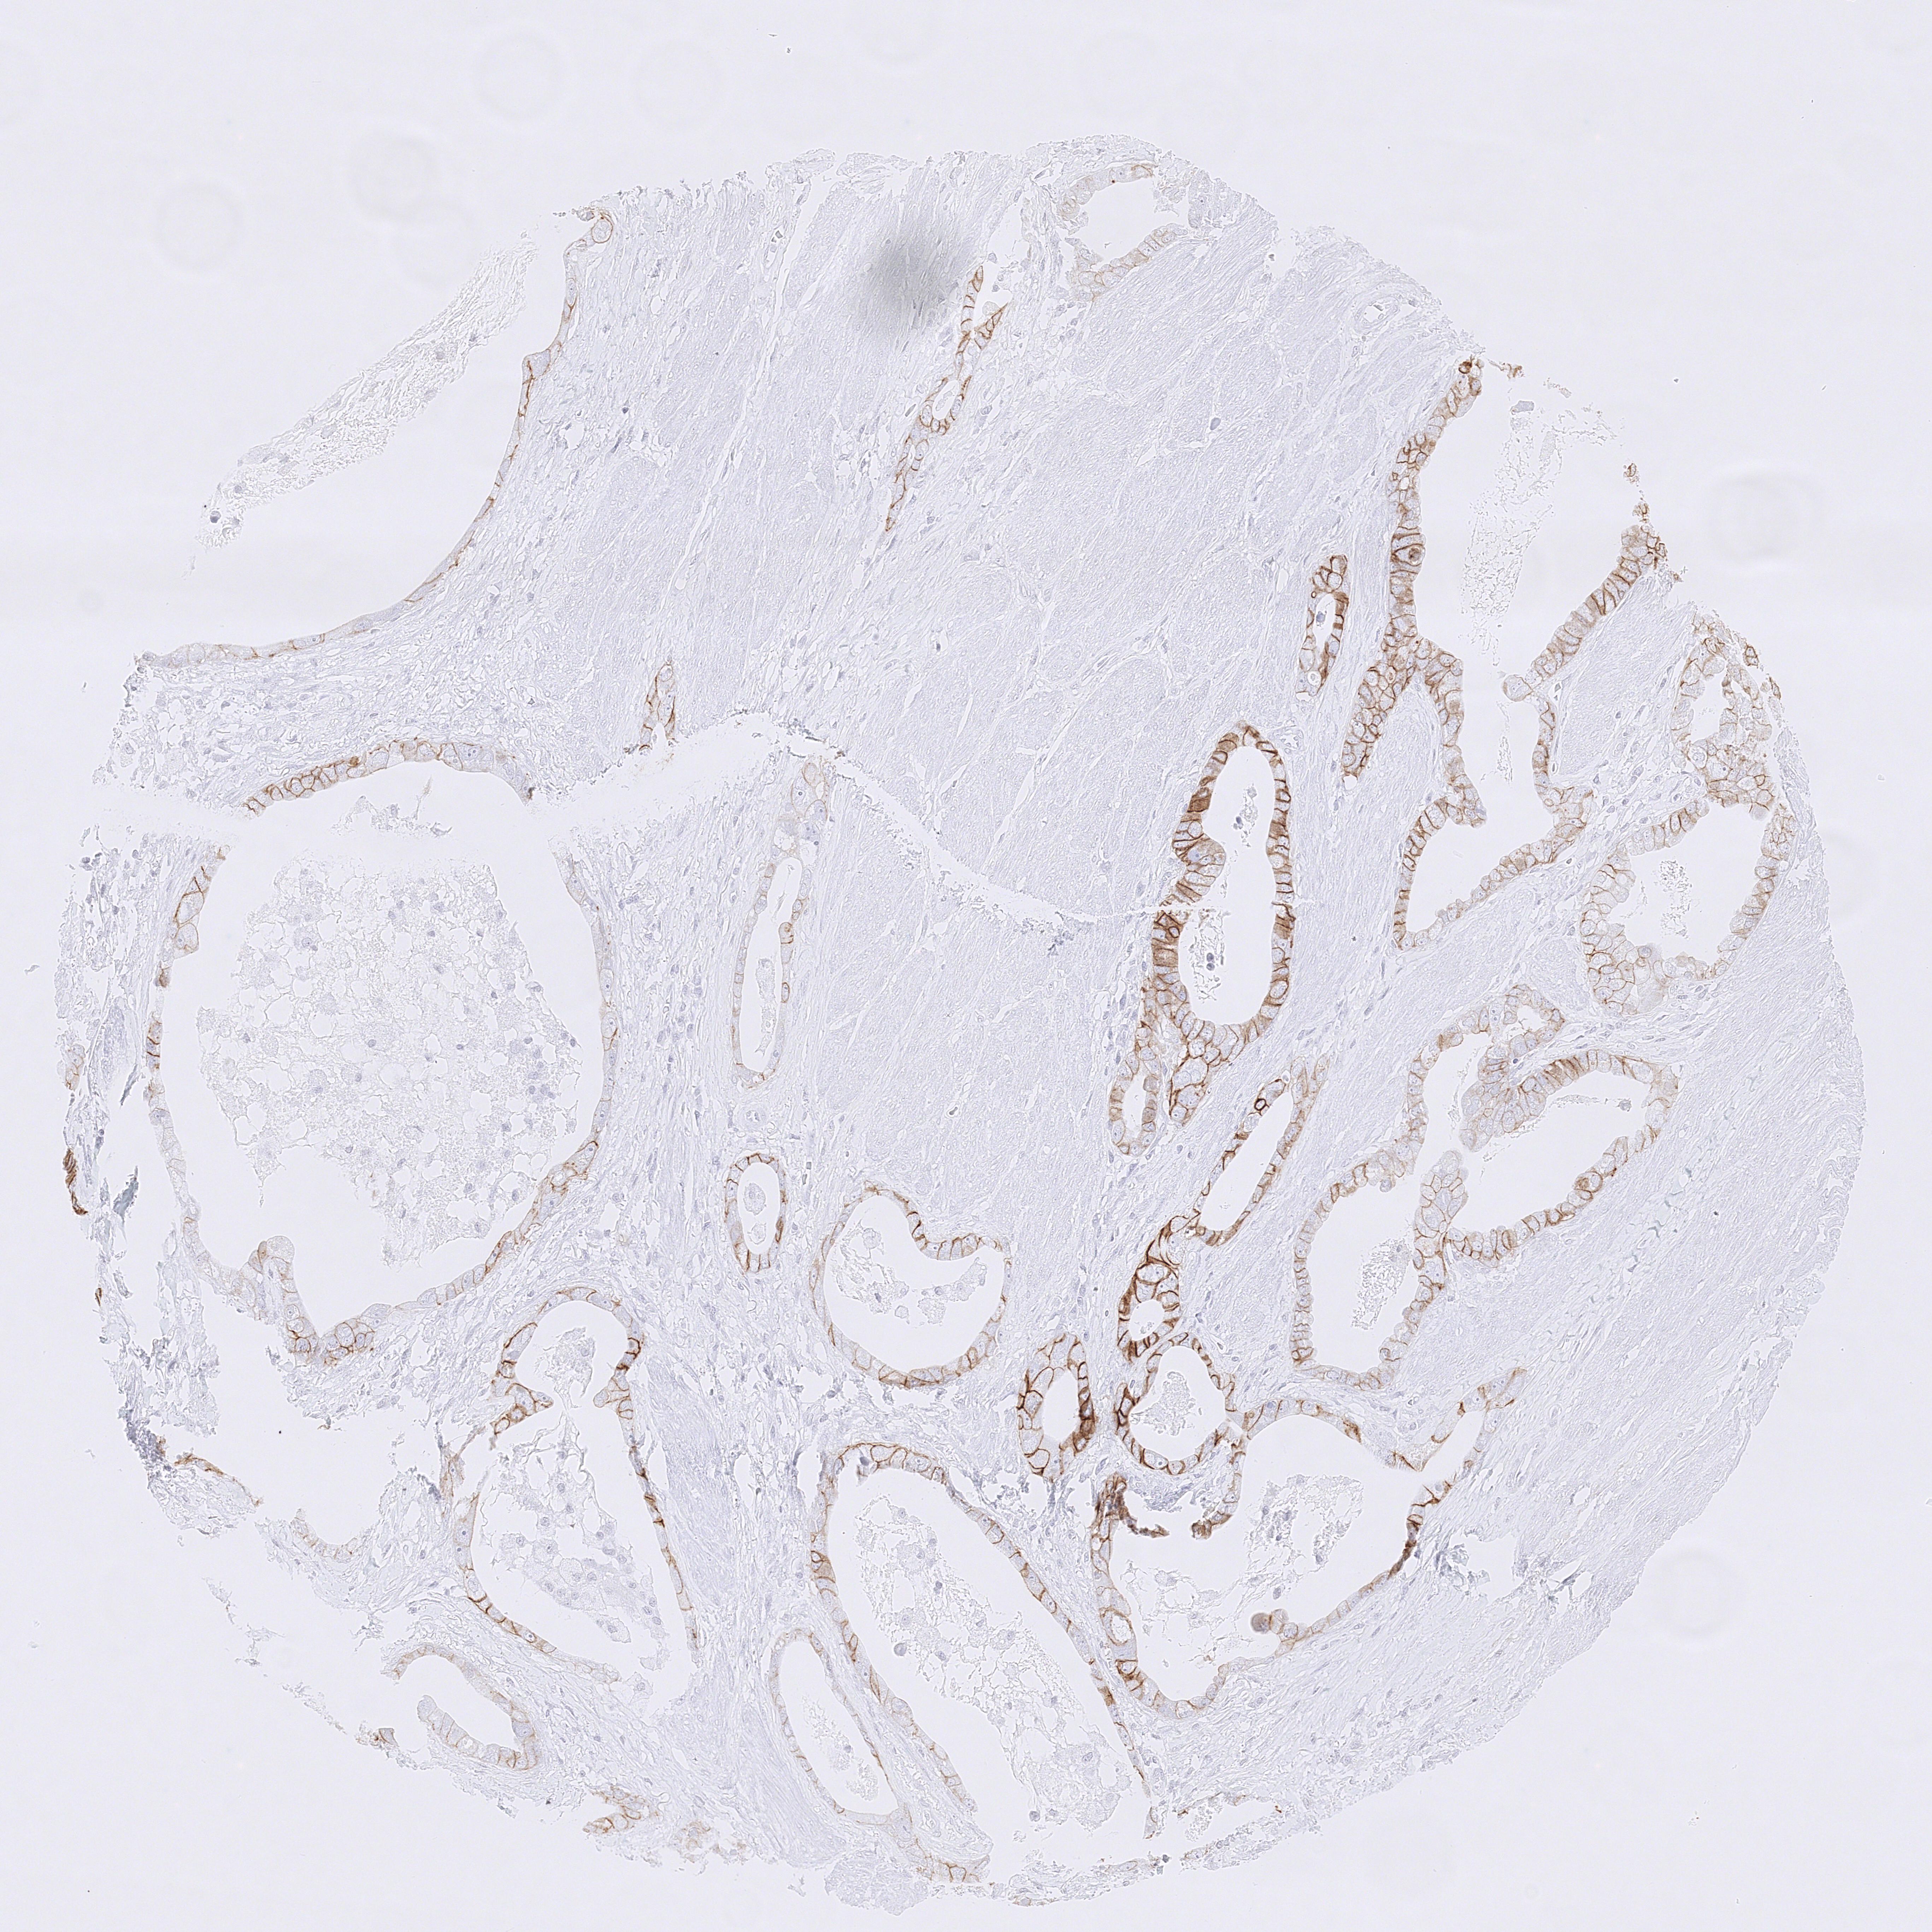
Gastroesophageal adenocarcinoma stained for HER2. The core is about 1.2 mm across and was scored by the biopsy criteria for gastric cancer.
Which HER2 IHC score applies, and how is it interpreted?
IHC score: 3+ (positive).